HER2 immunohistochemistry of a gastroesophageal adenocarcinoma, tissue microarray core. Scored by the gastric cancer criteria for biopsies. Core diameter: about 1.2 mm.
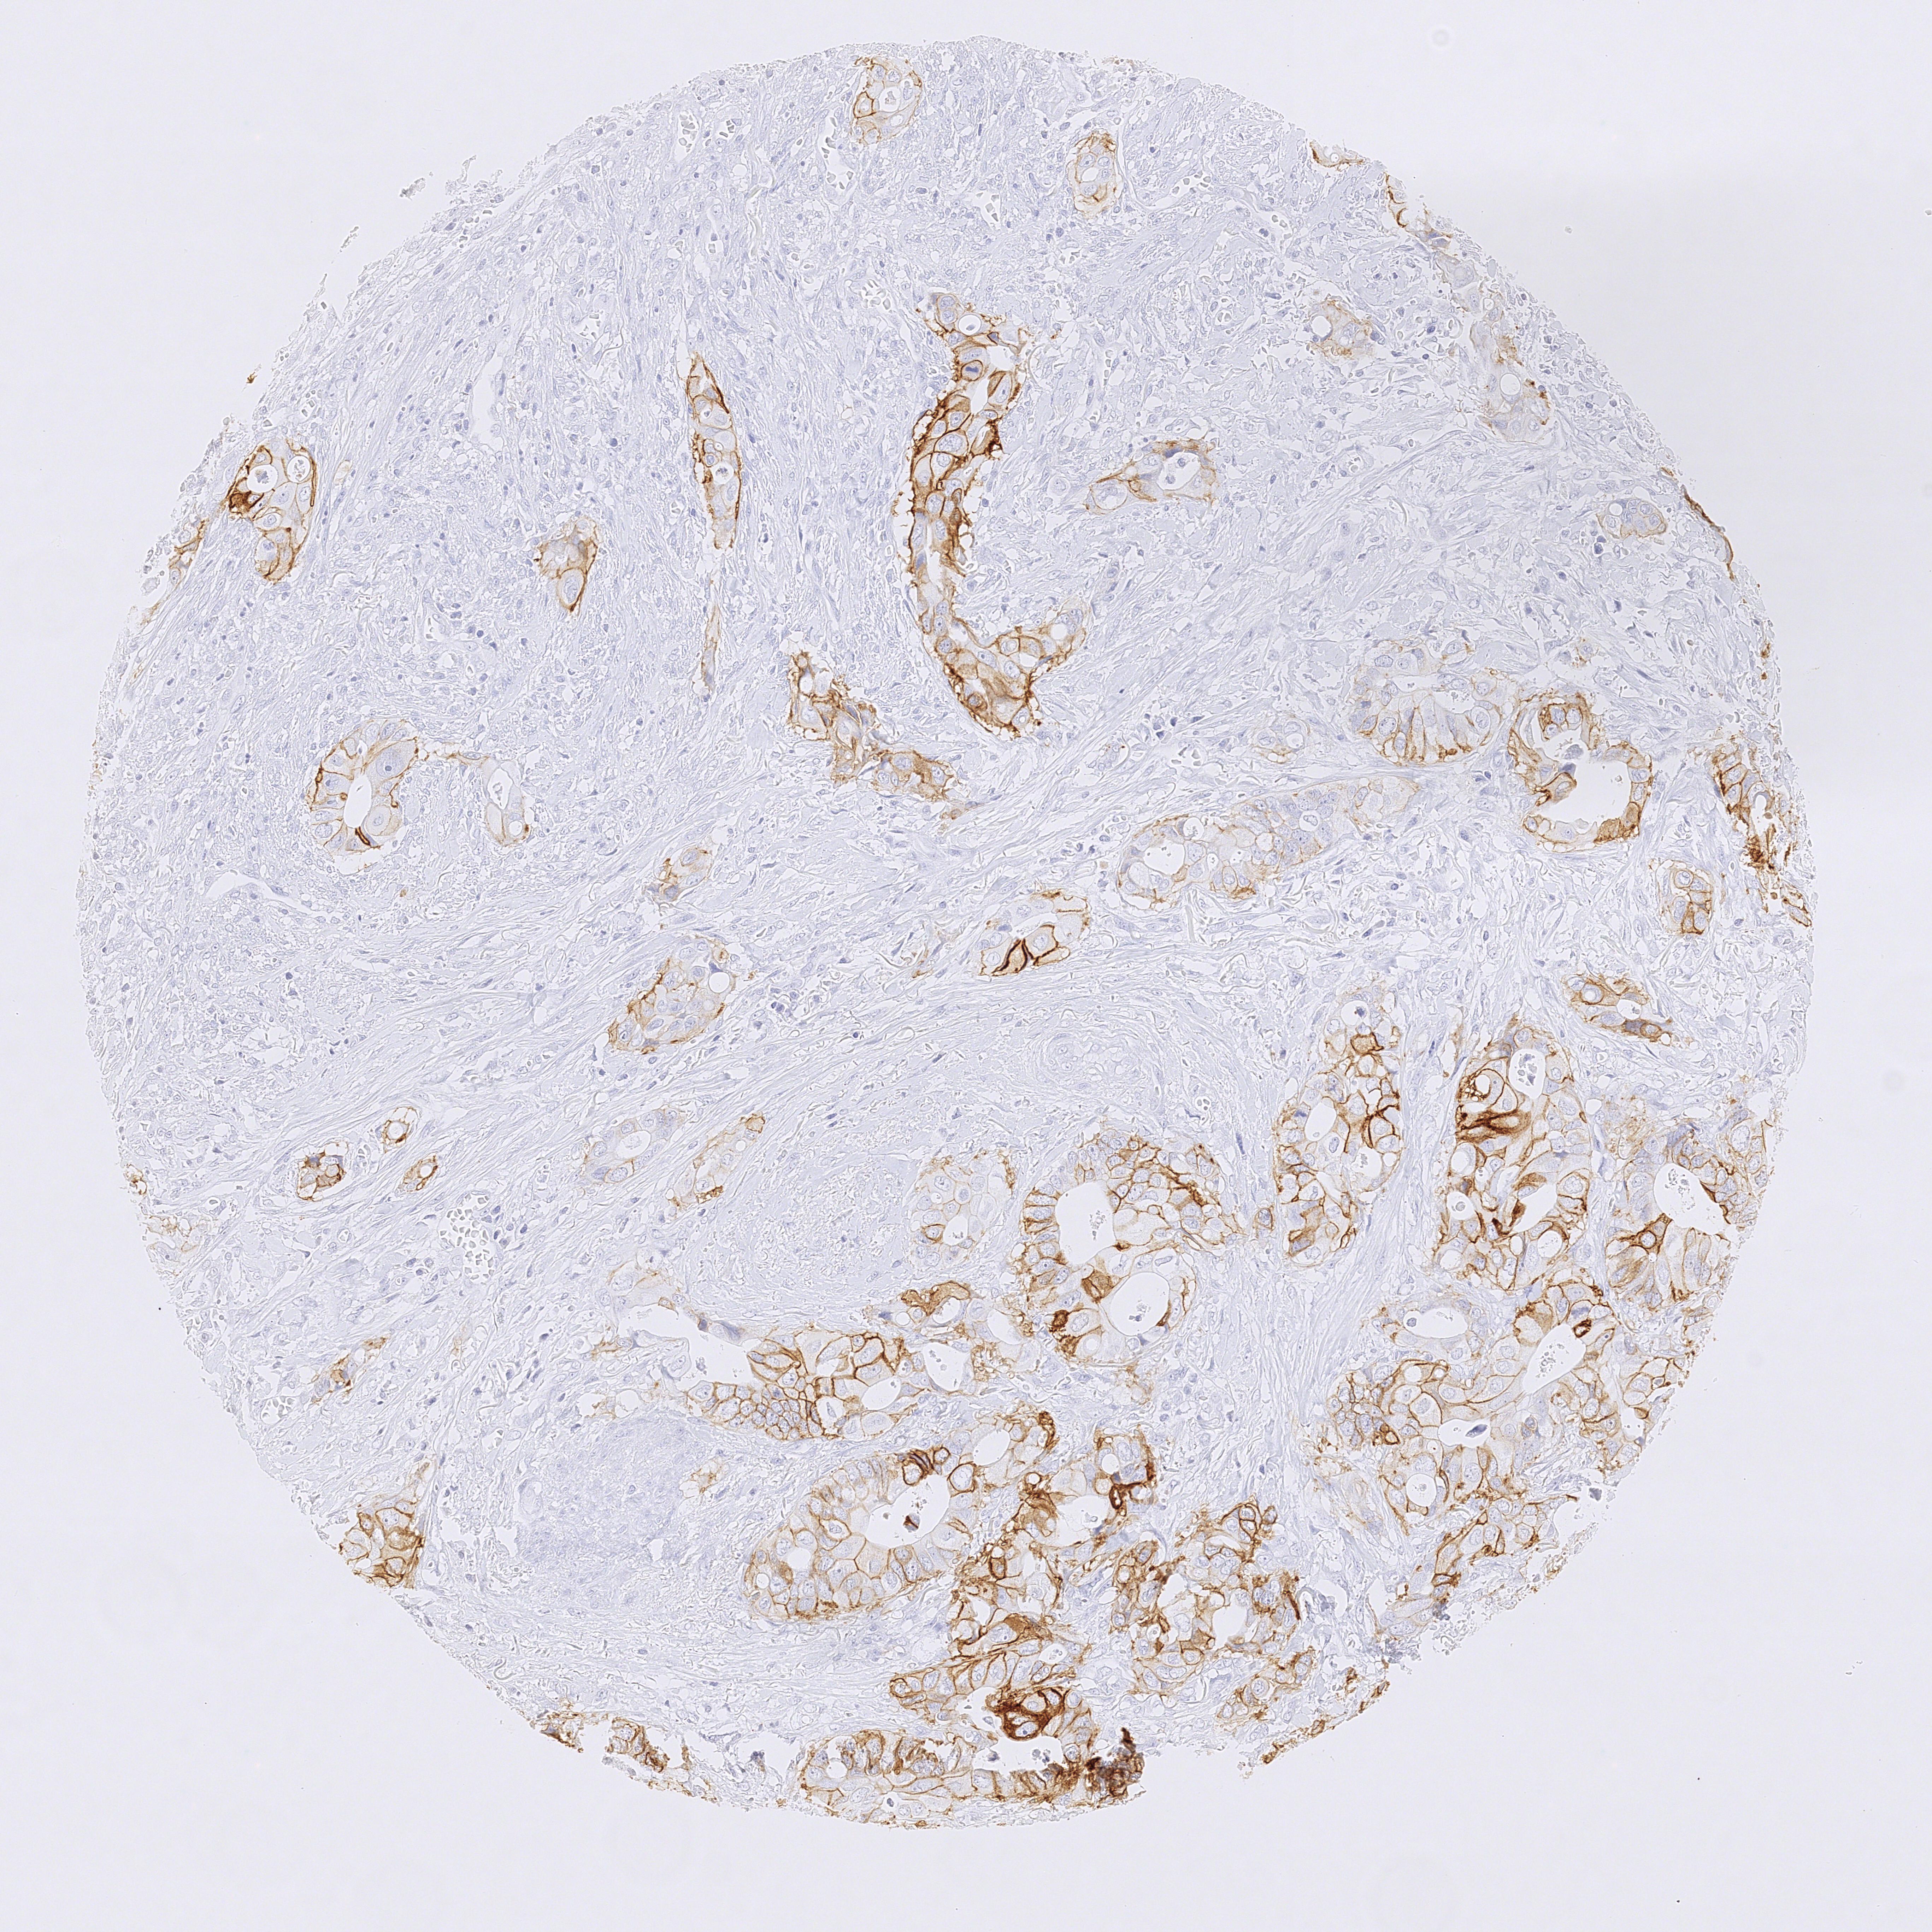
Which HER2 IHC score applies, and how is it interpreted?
IHC score 2+, equivocal.
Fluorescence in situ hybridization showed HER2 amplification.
The final HER2 status is positive.